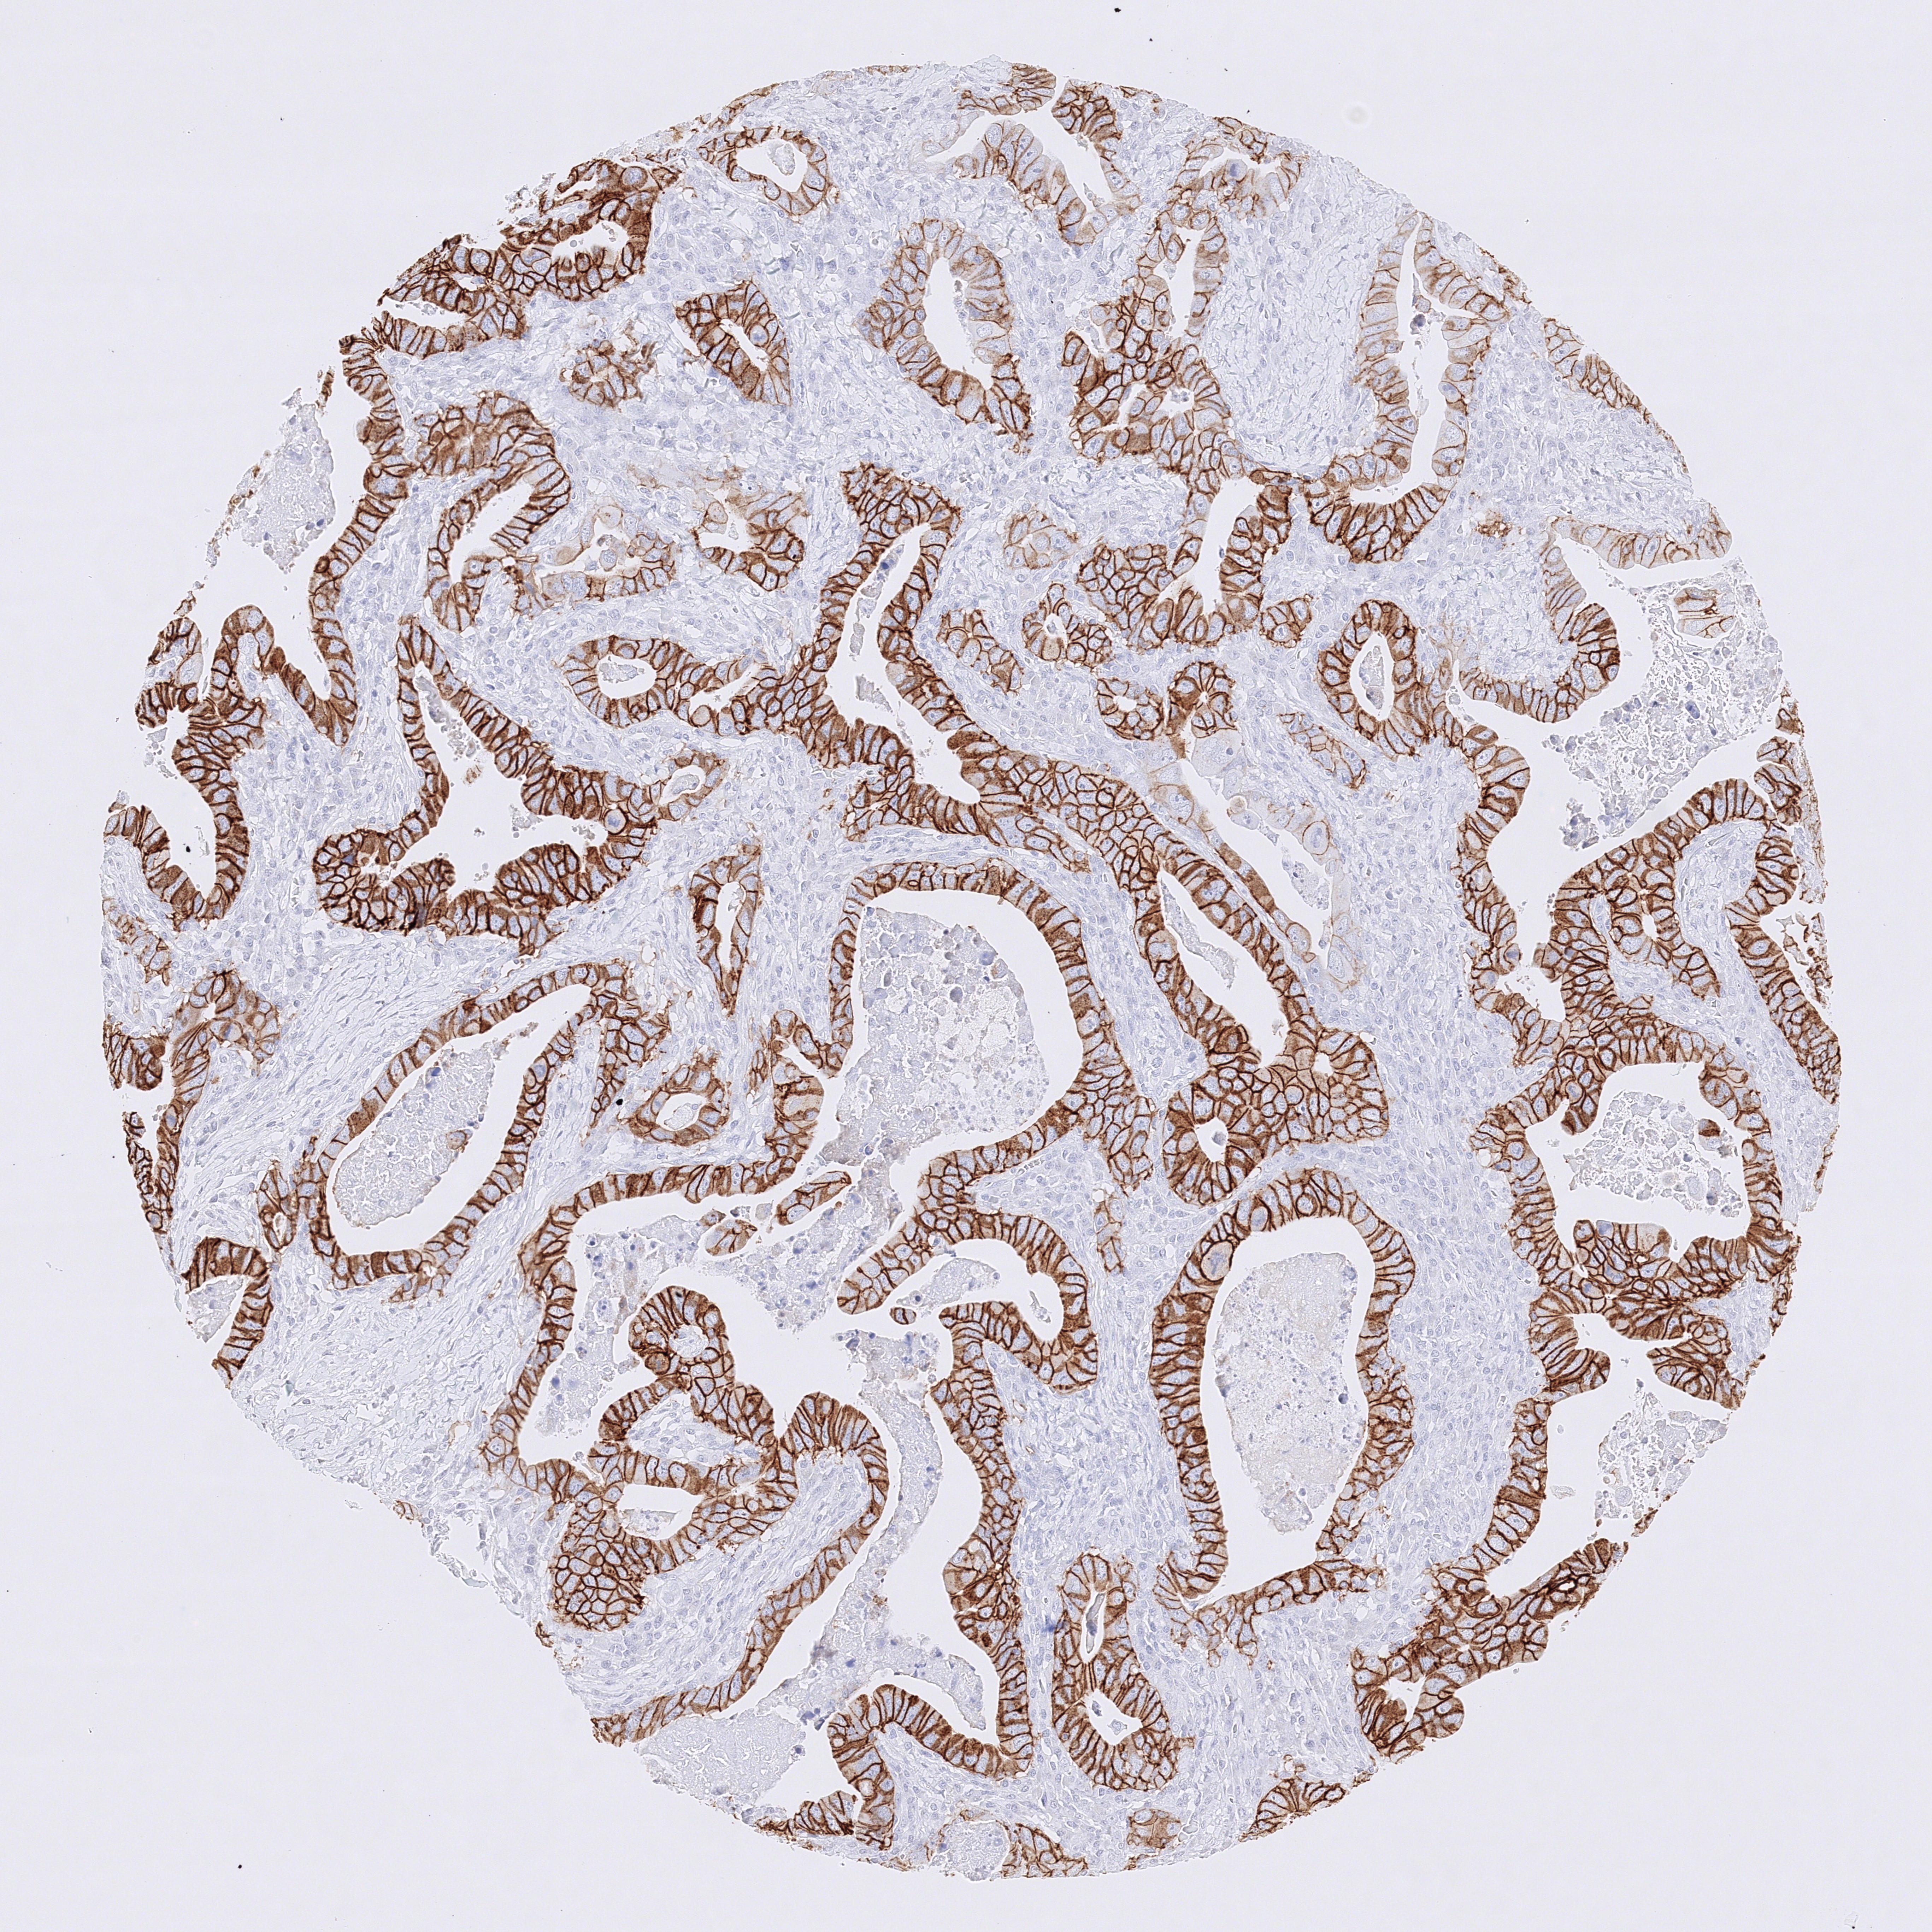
HER2 IHC on a tissue microarray spot of gastroesophageal adenocarcinoma.
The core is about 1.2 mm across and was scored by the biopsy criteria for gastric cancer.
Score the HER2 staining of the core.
IHC score 3+, defined as strong complete, basolateral or lateral membrane staining in a group of at least 5 tumor cells. The result is positive.